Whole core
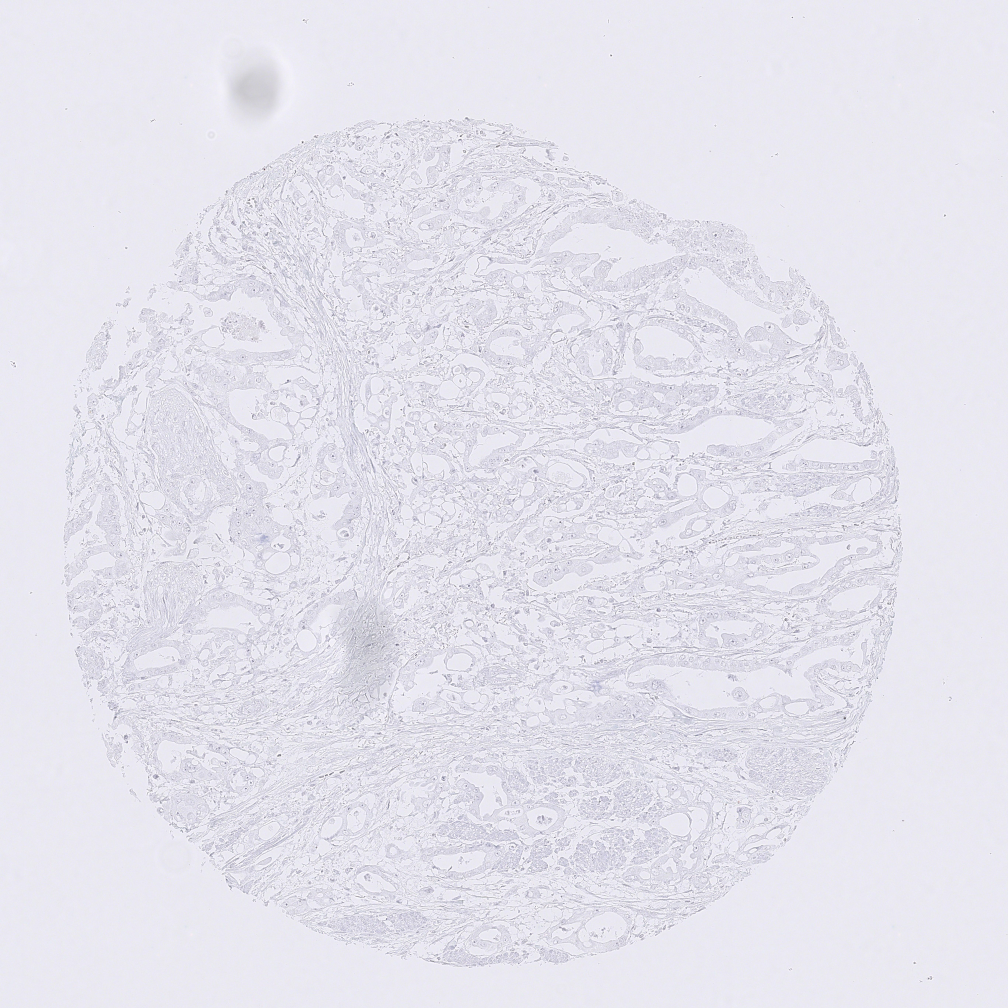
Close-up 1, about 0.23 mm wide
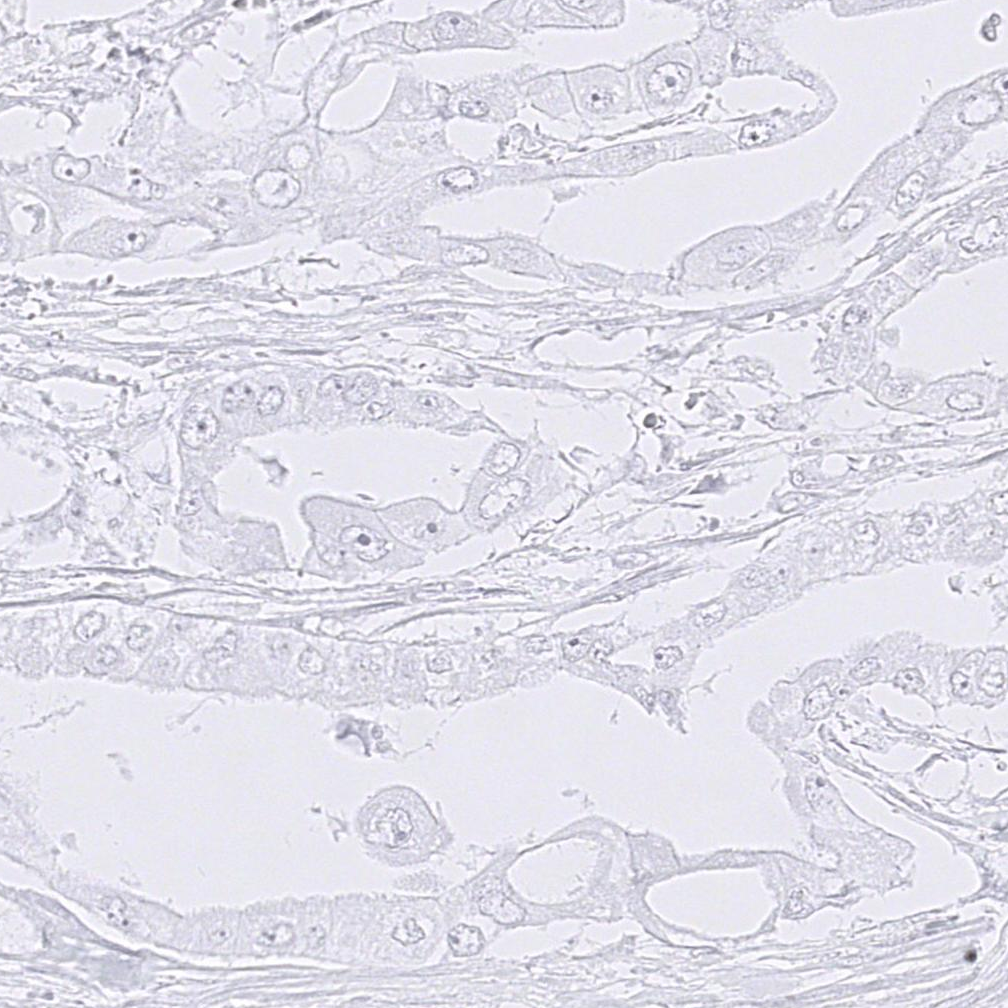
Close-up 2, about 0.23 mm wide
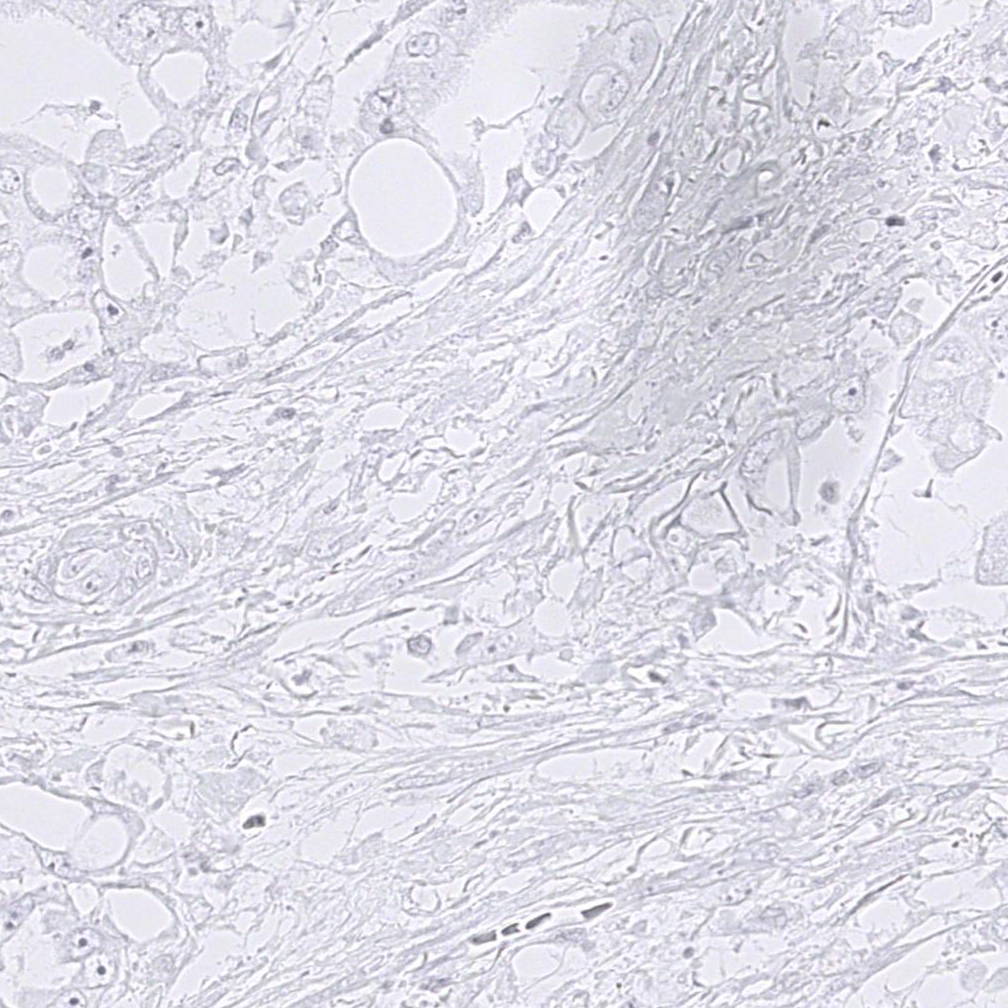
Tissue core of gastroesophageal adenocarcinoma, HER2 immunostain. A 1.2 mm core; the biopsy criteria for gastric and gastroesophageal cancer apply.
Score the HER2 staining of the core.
Negative for HER2 by immunohistochemistry (score 0).